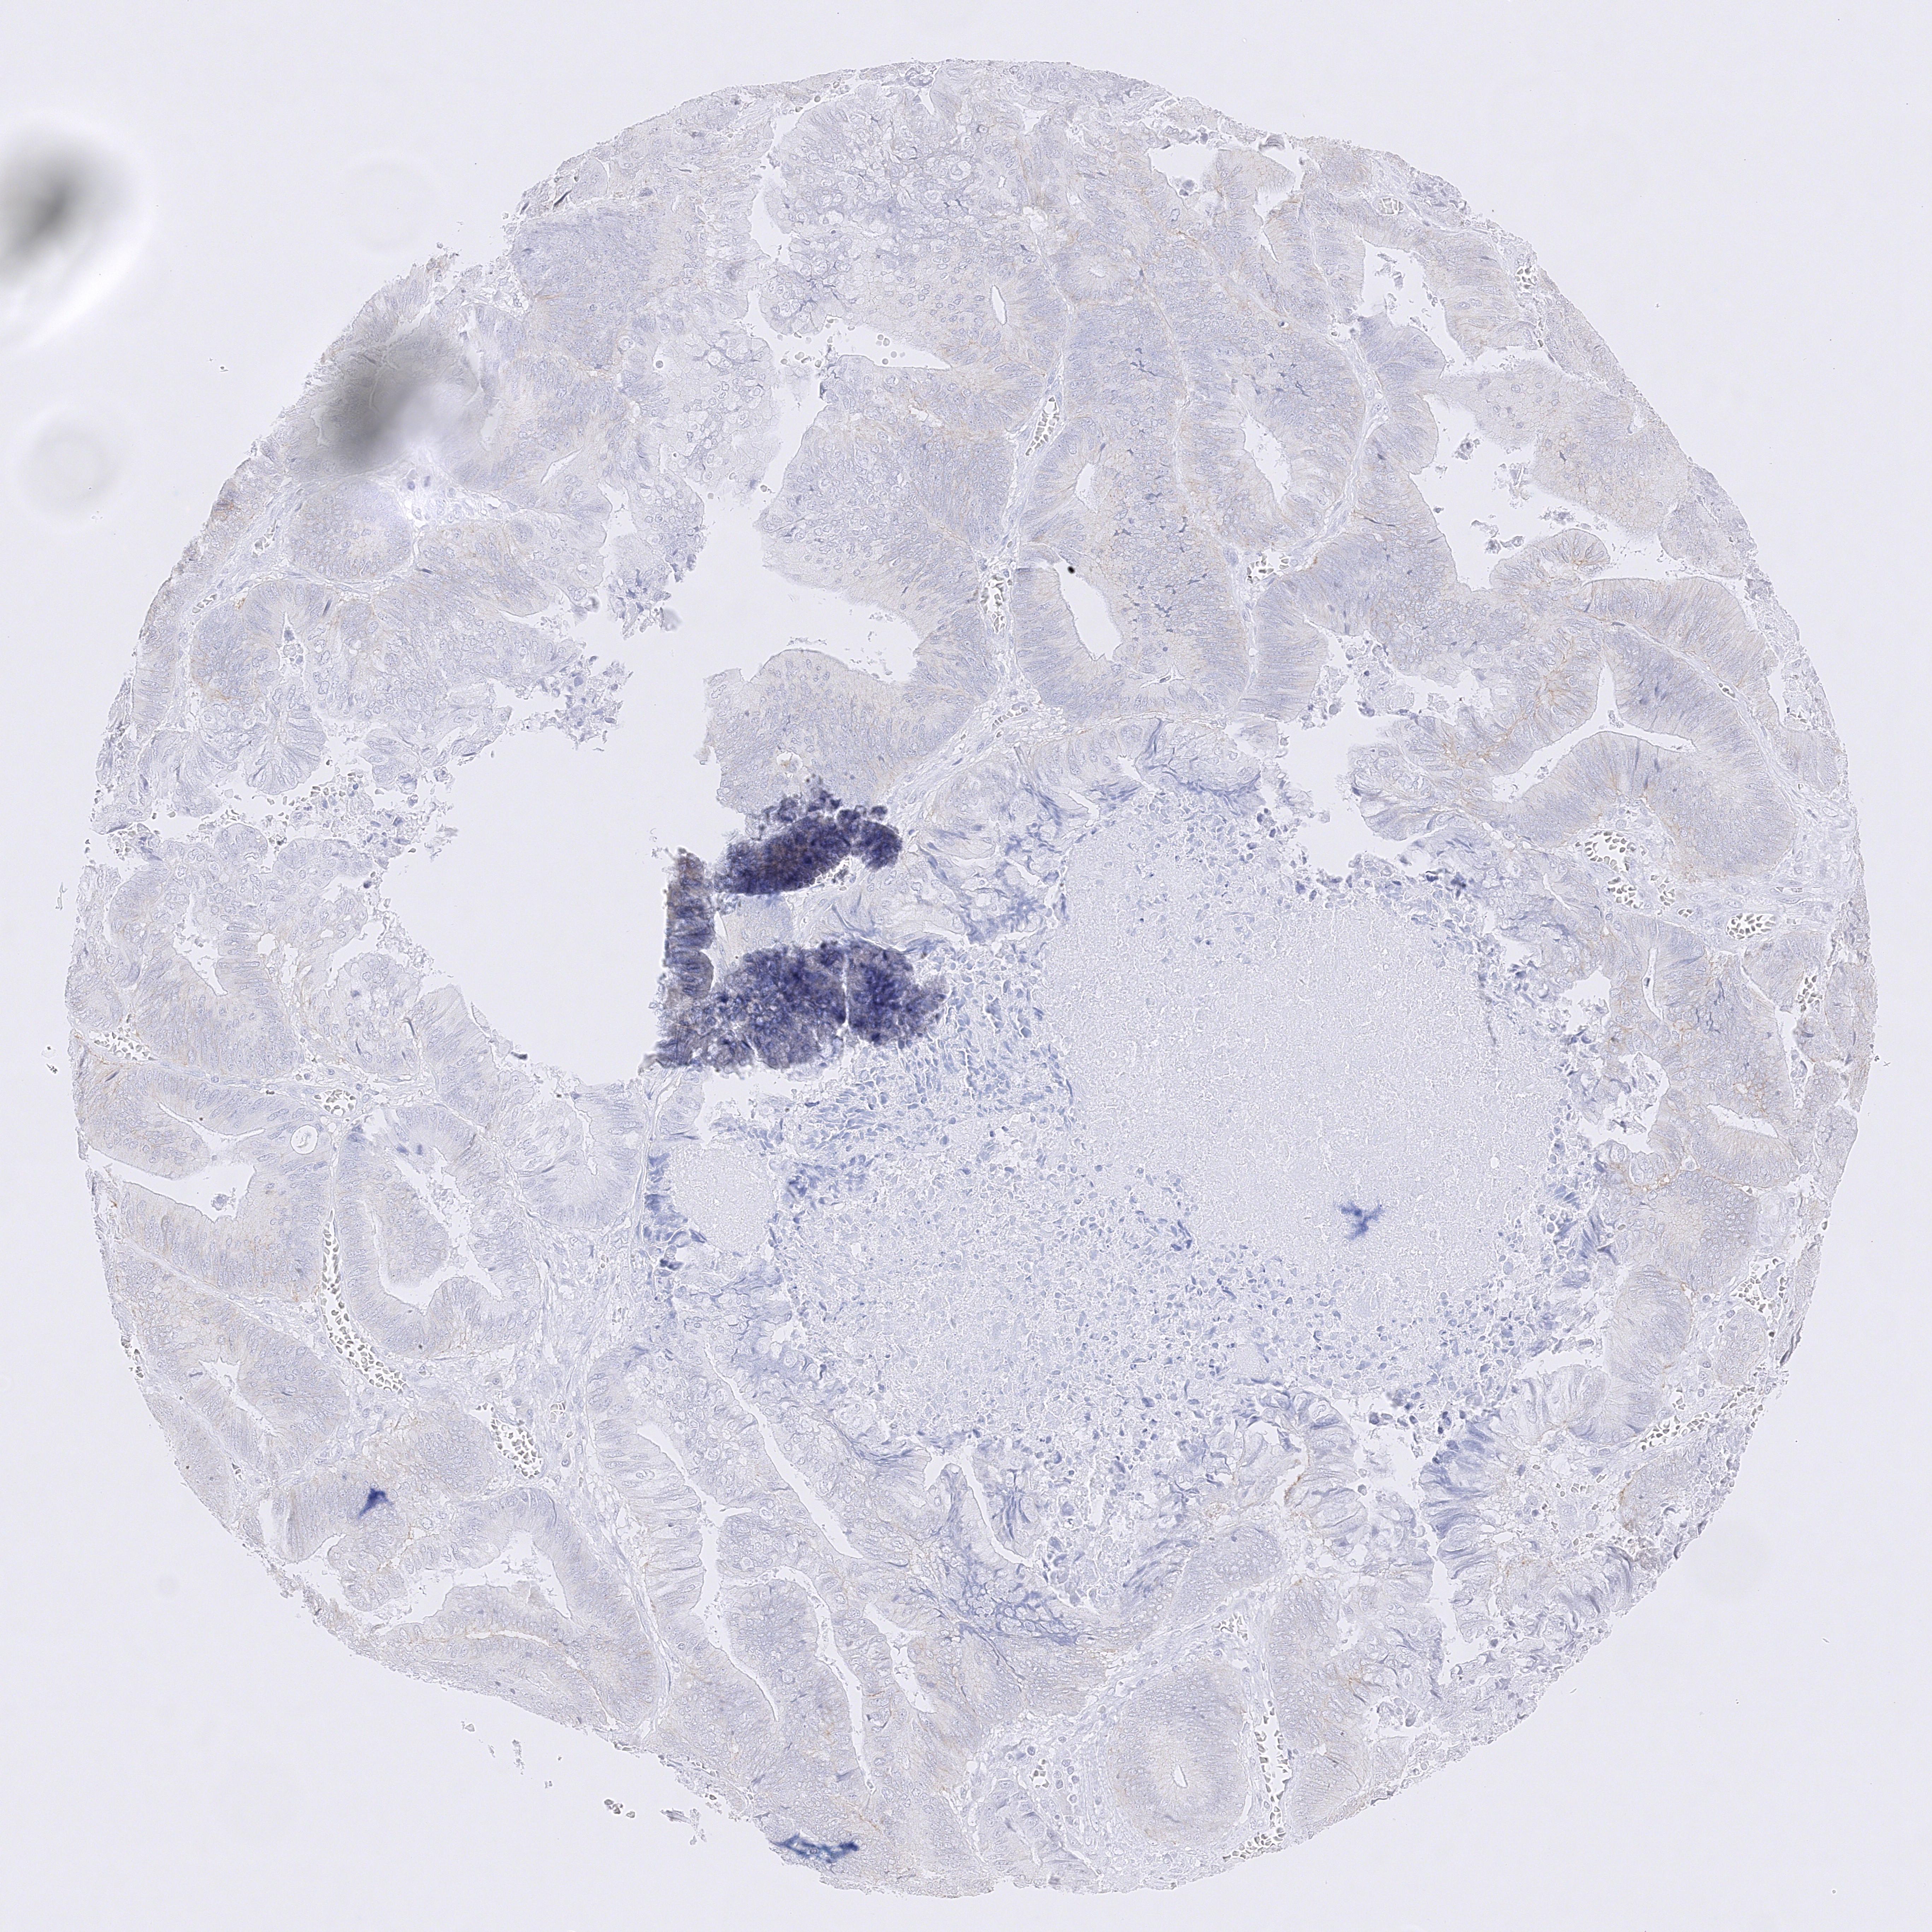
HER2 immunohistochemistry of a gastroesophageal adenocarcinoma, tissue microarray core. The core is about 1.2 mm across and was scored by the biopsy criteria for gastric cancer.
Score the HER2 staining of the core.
Score 0, which is negative.